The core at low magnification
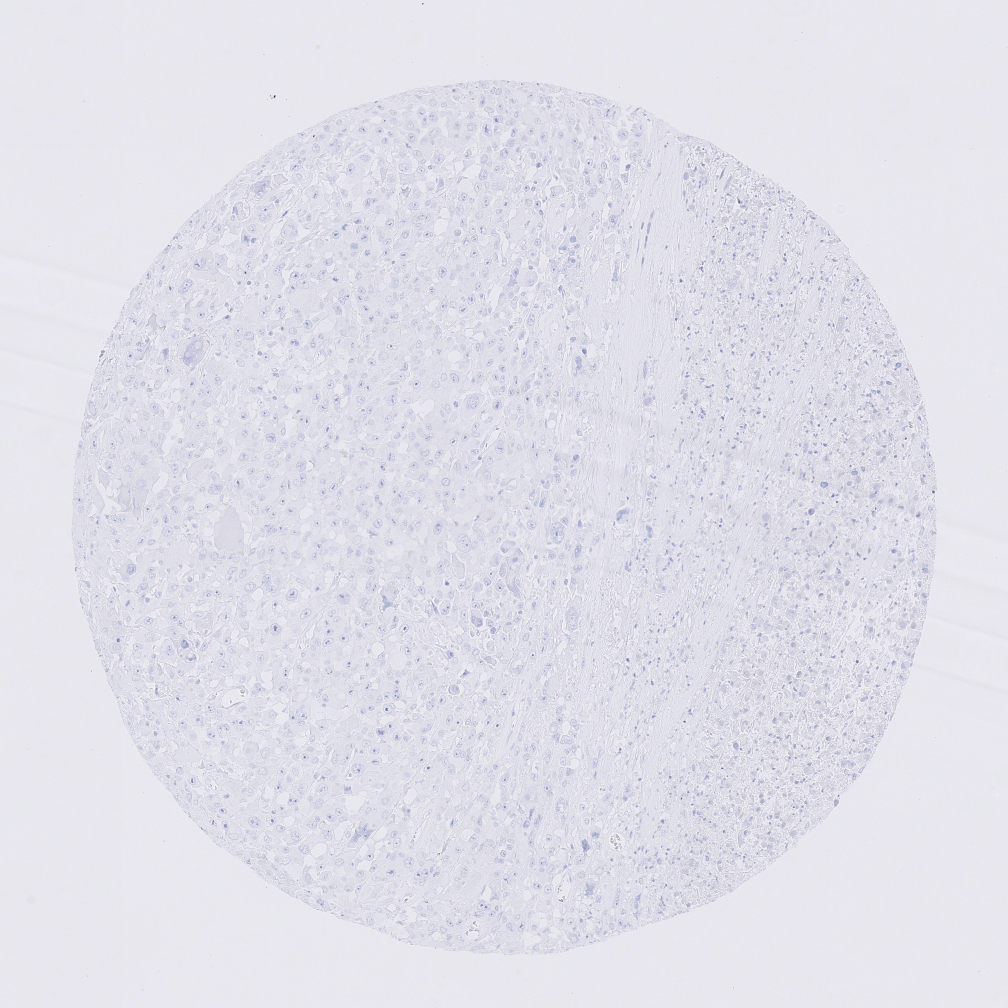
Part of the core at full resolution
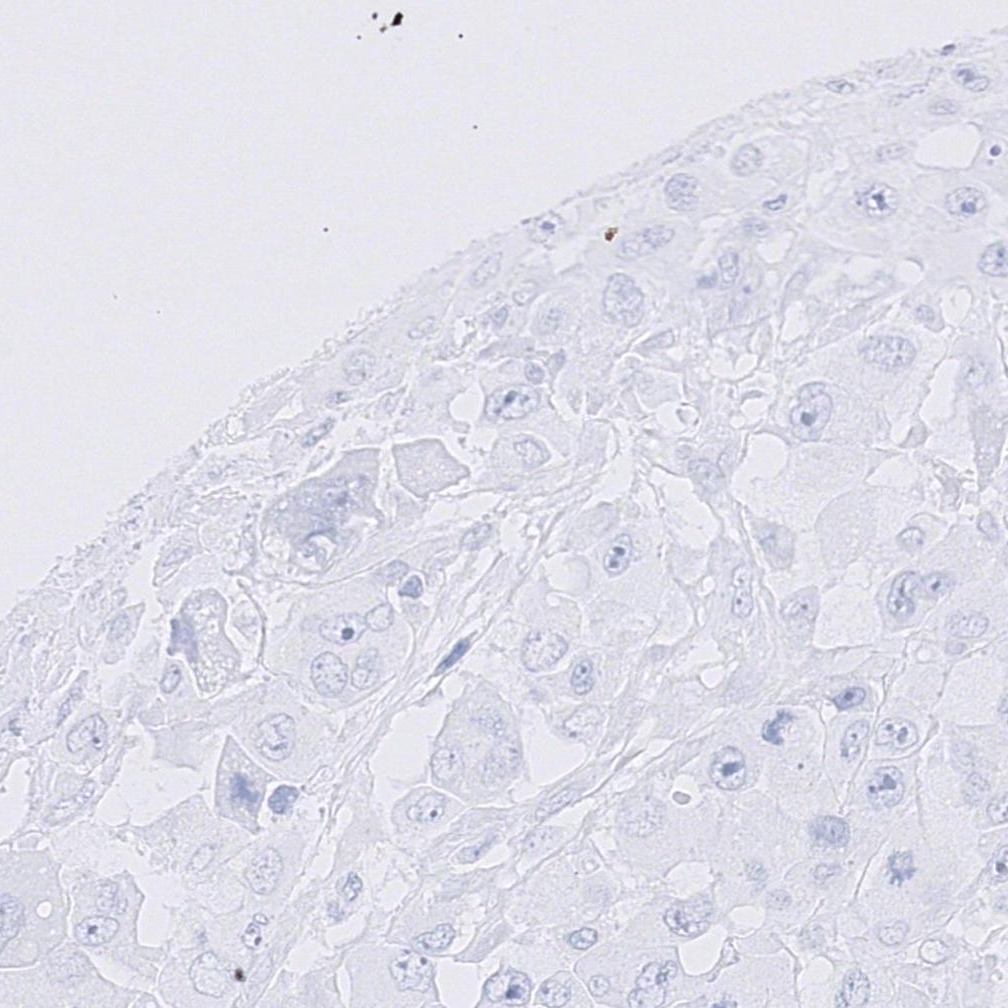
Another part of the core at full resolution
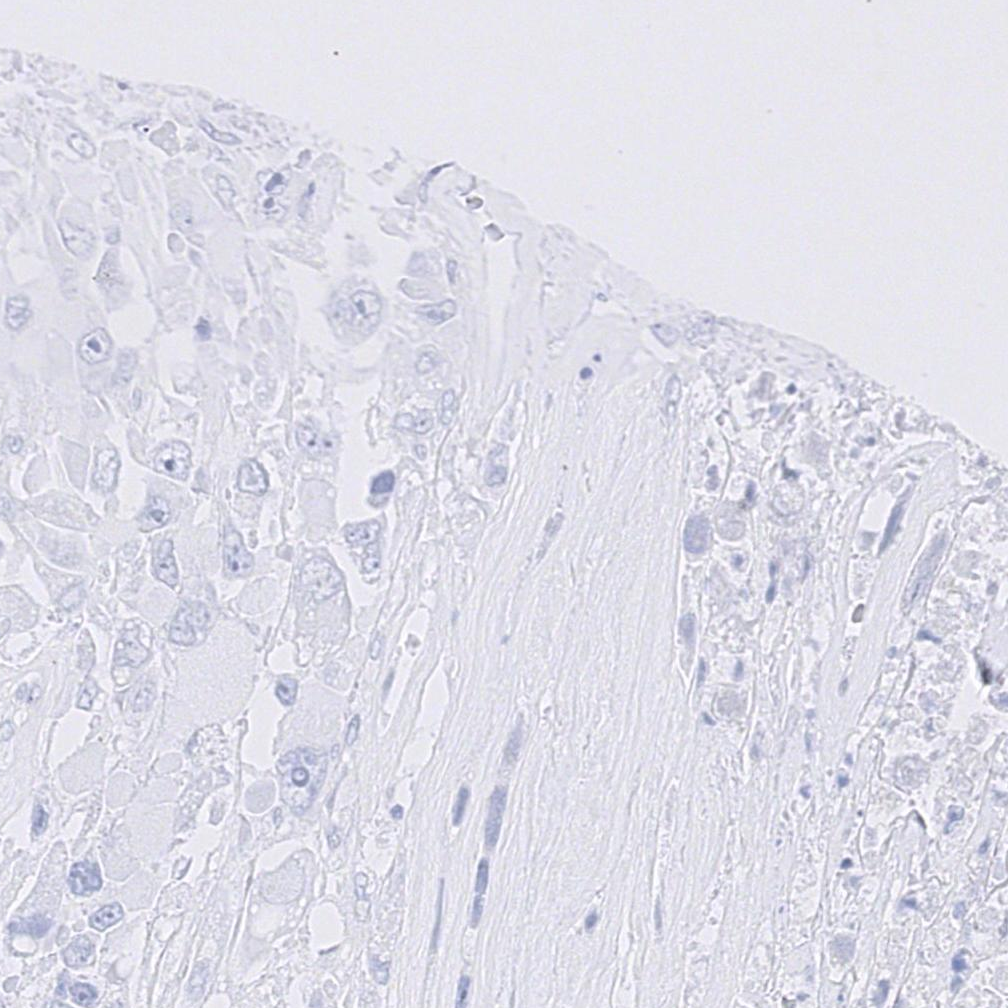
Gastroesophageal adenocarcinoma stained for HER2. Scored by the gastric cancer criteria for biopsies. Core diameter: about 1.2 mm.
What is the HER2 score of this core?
HER2 score 0, defined as no group of 5 or more tumor cells with membrane staining. The result is negative.